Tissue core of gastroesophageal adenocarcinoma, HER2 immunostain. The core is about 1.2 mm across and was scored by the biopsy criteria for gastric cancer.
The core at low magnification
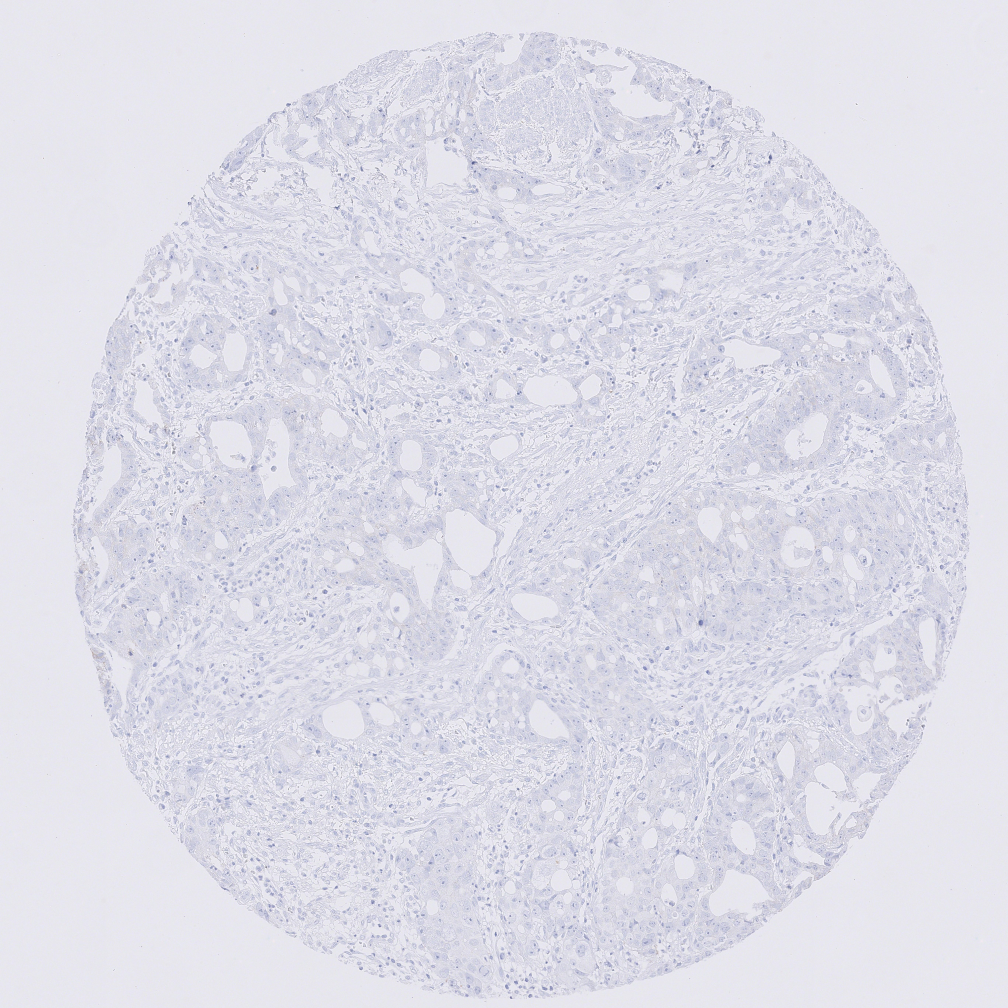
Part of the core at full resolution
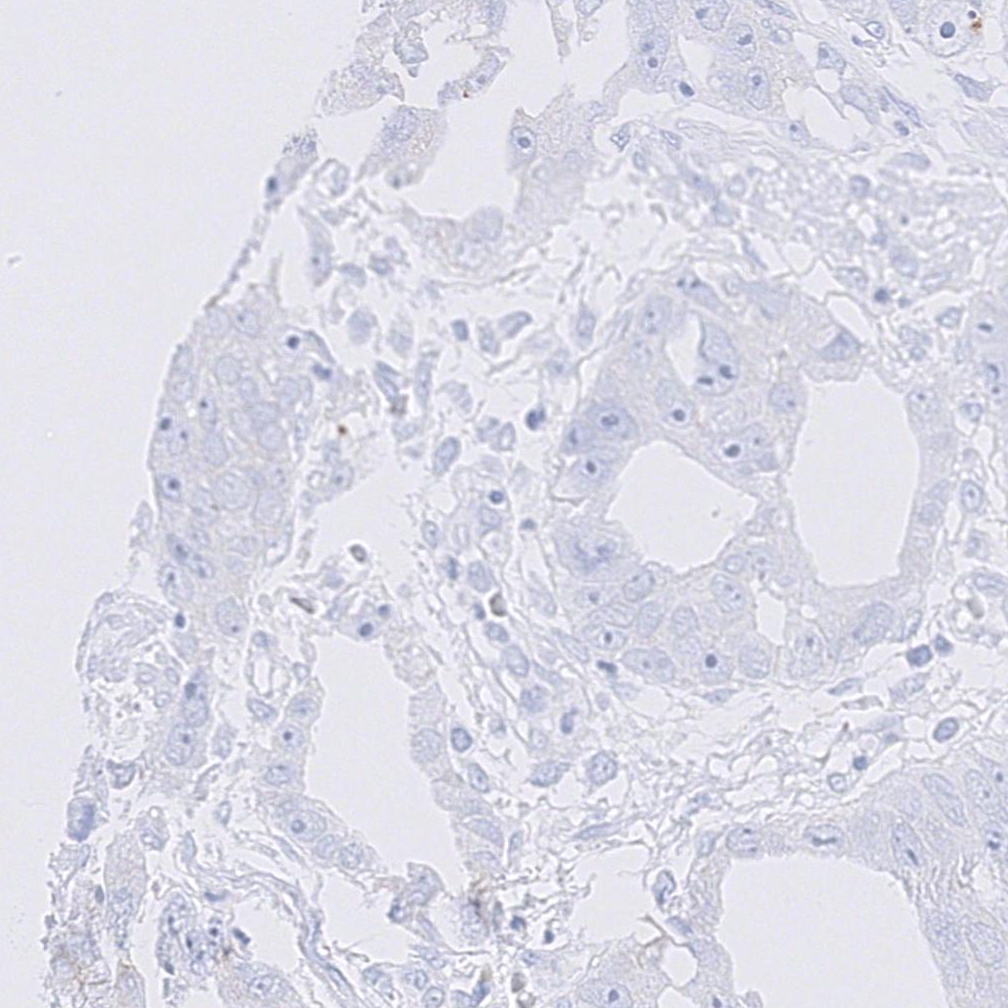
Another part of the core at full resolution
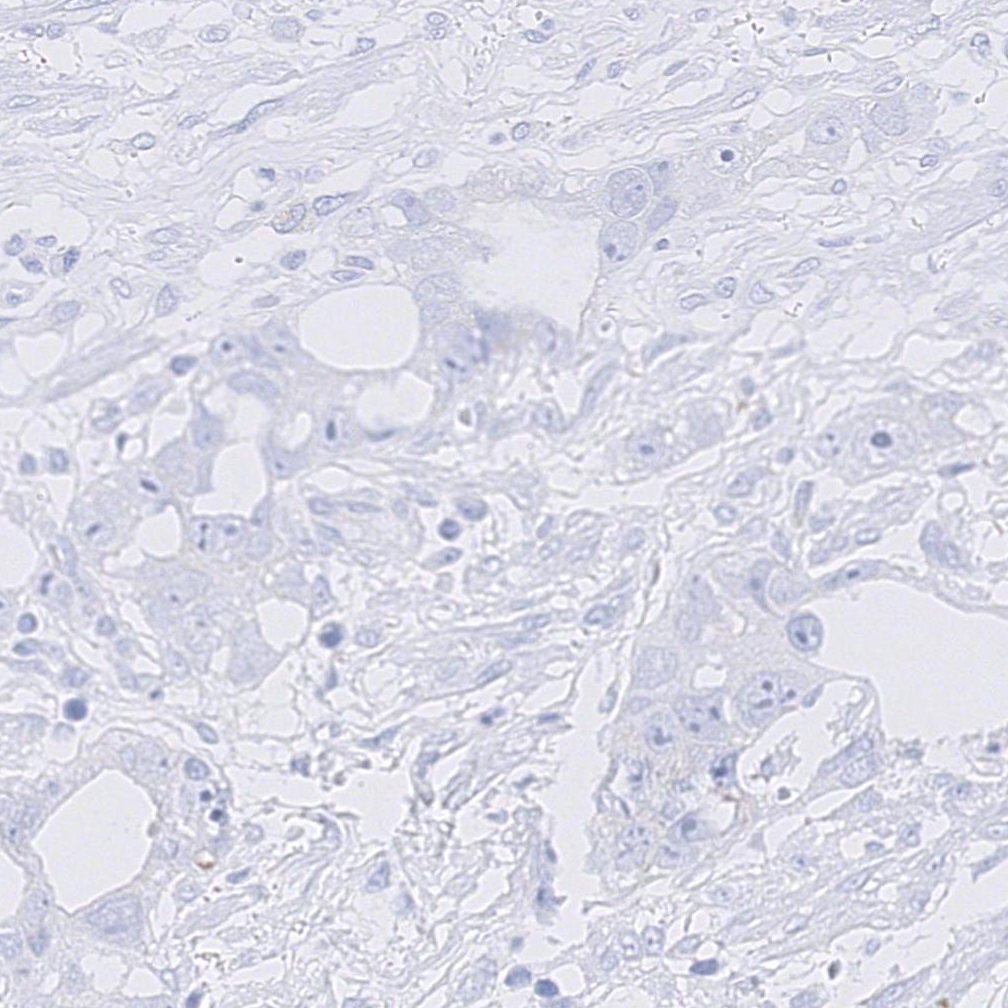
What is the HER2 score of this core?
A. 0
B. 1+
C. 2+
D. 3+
A. 0